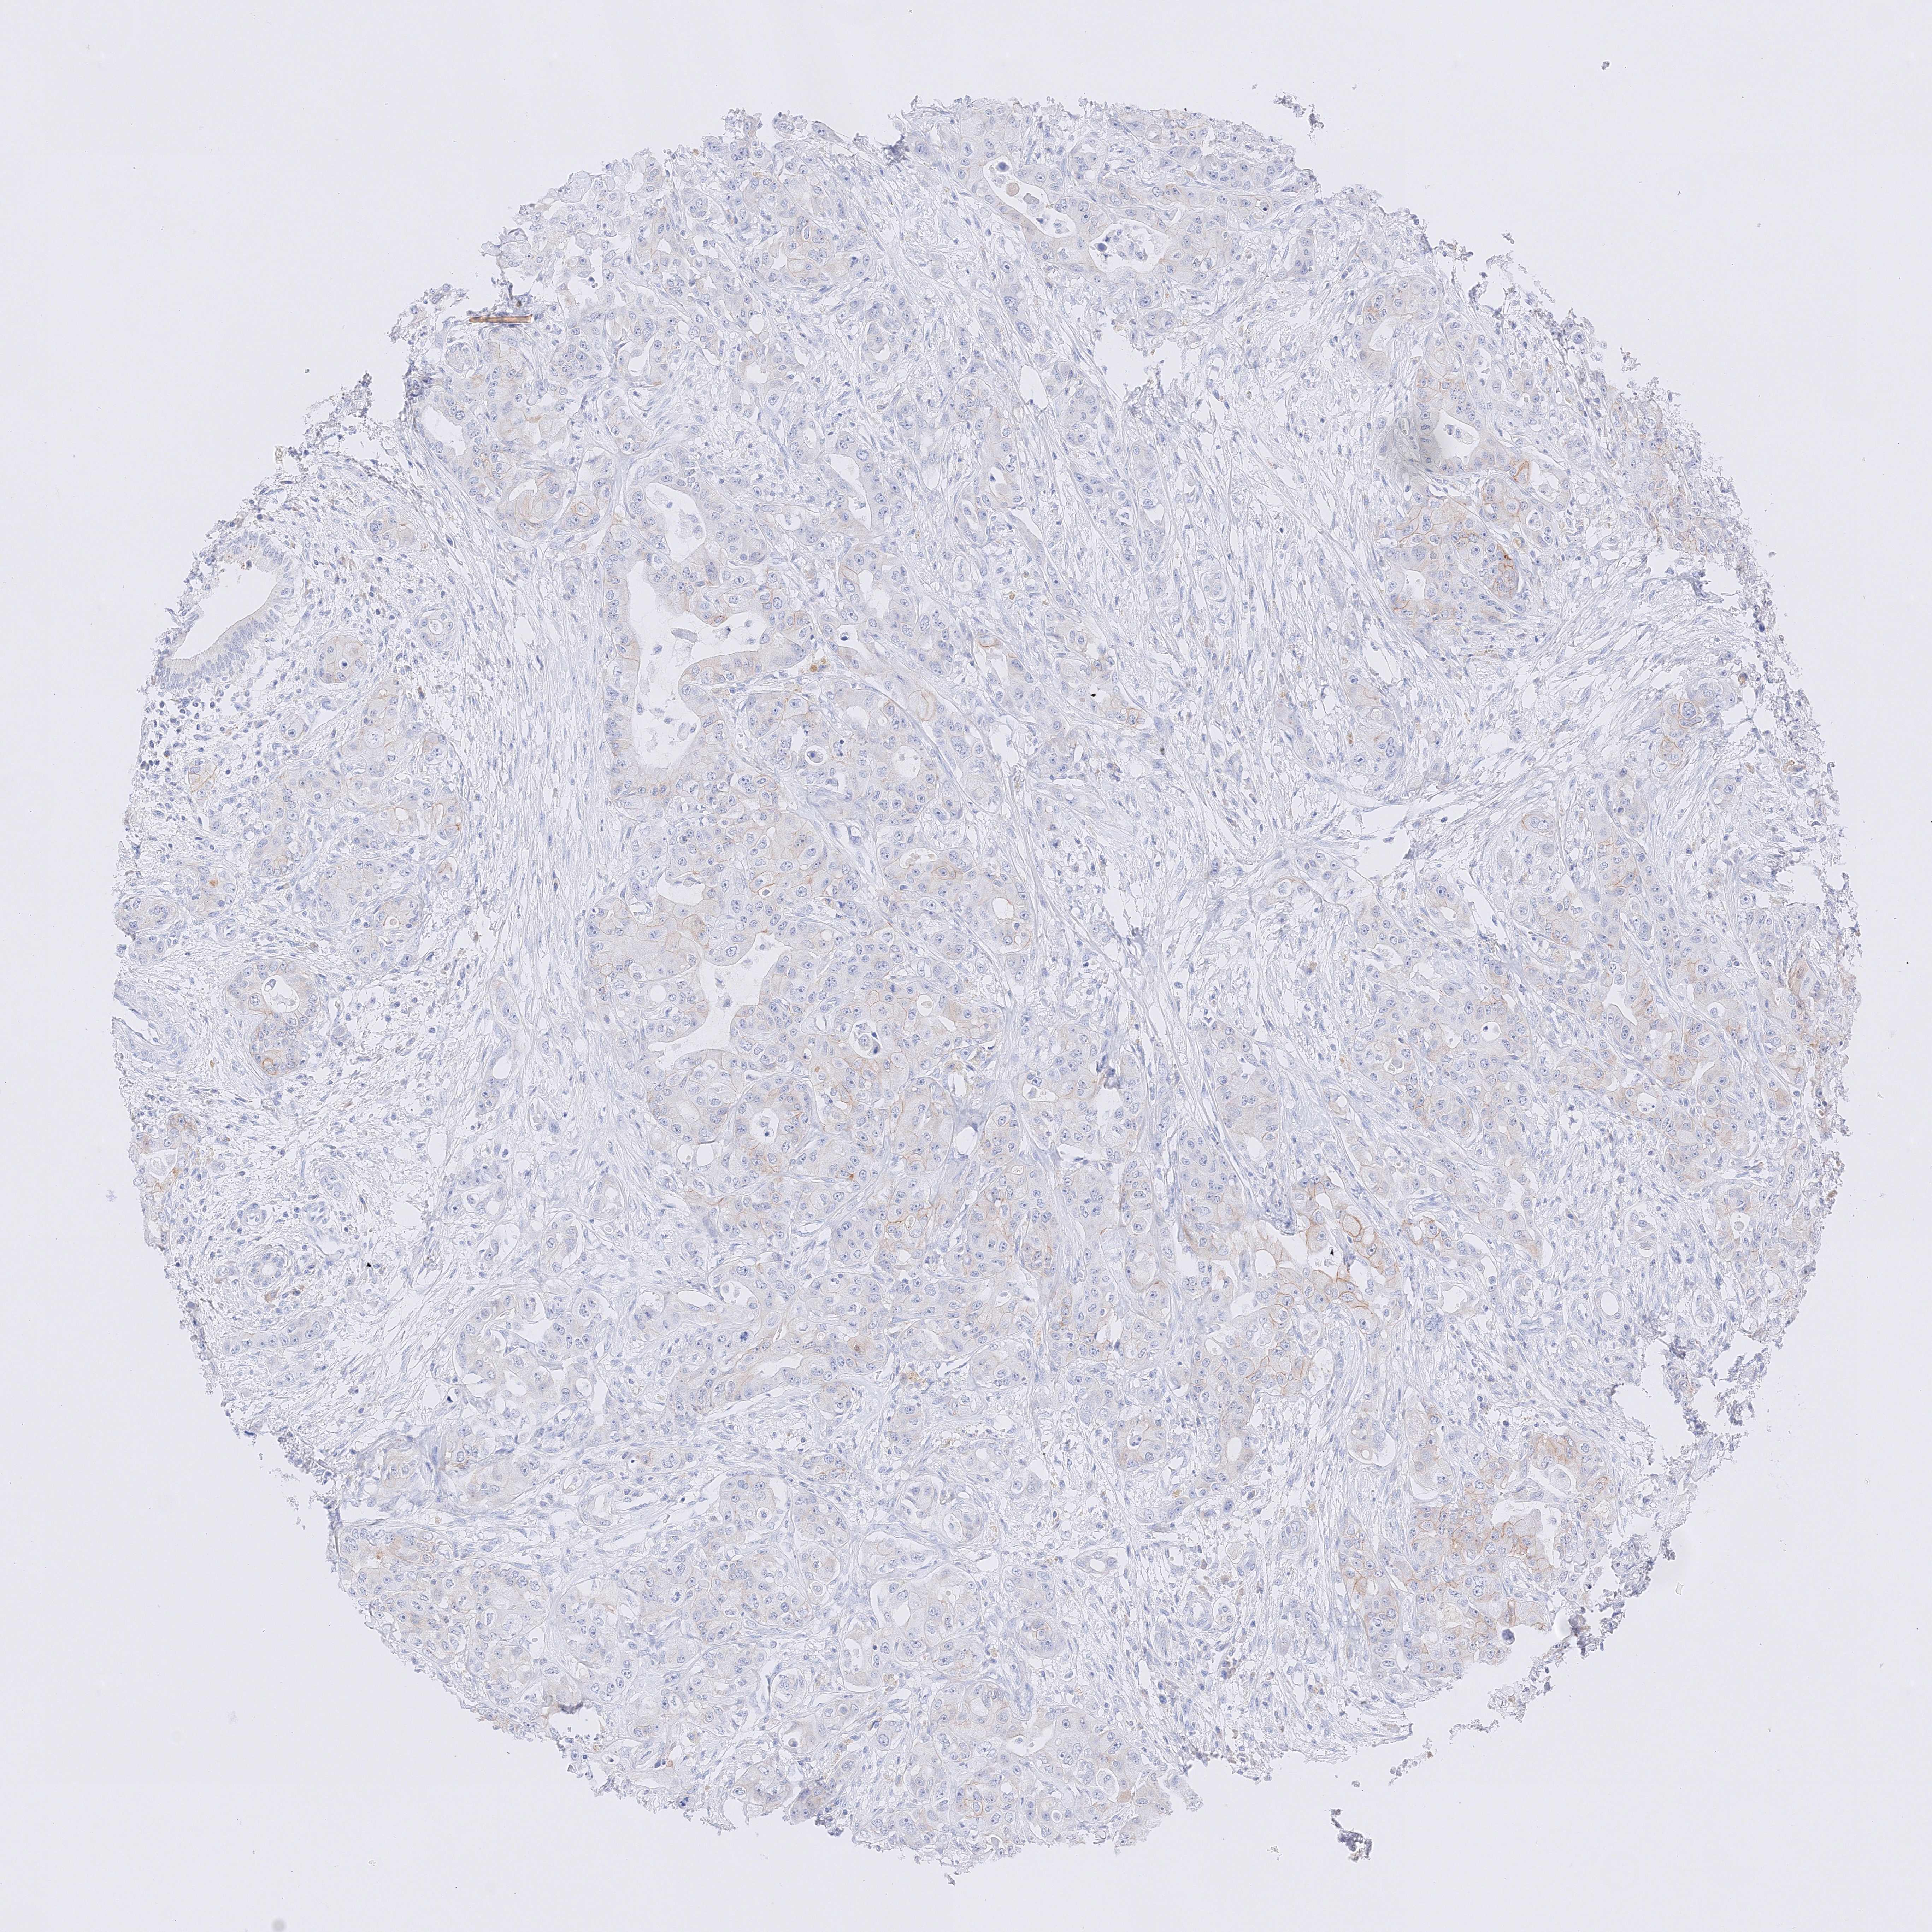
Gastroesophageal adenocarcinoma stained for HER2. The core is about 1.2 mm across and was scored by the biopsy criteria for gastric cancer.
HER2 status: negative.